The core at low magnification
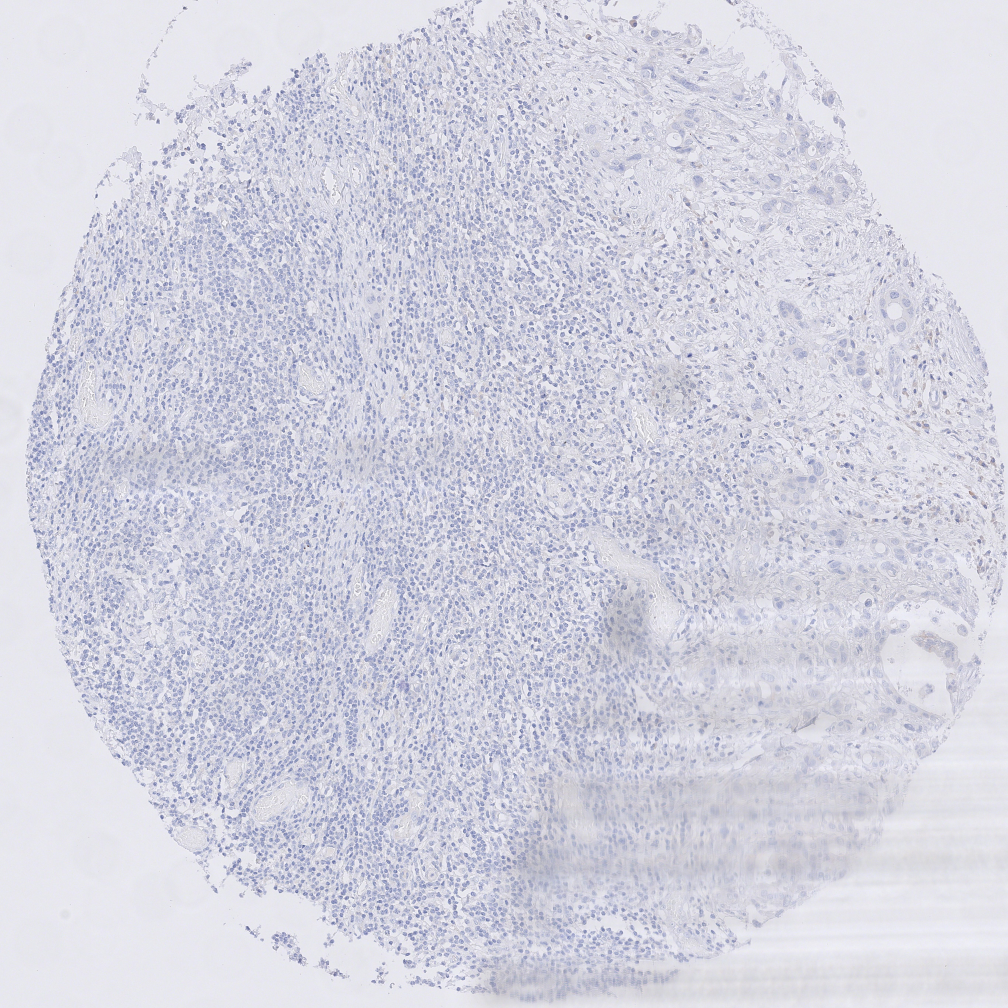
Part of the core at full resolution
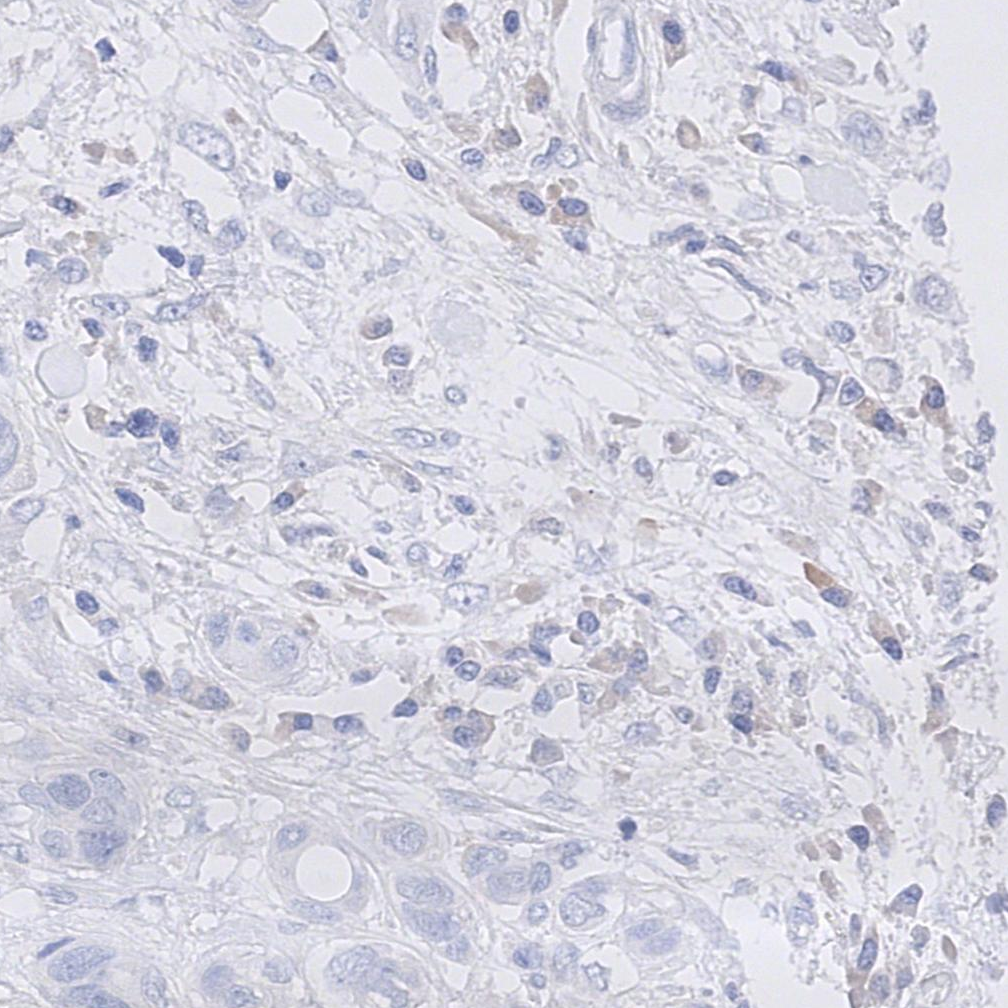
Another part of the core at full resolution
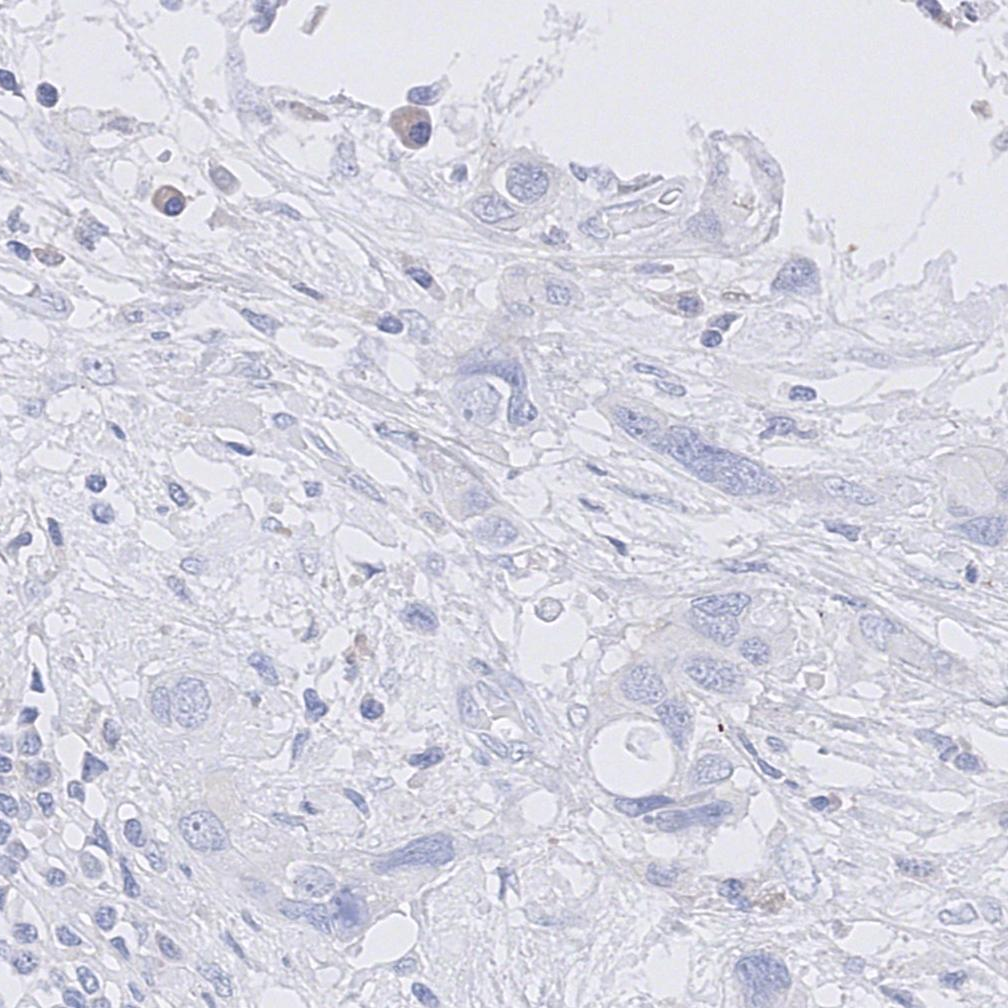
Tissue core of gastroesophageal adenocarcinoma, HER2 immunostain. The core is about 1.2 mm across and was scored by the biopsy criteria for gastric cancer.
This core's HER2 status is negative.